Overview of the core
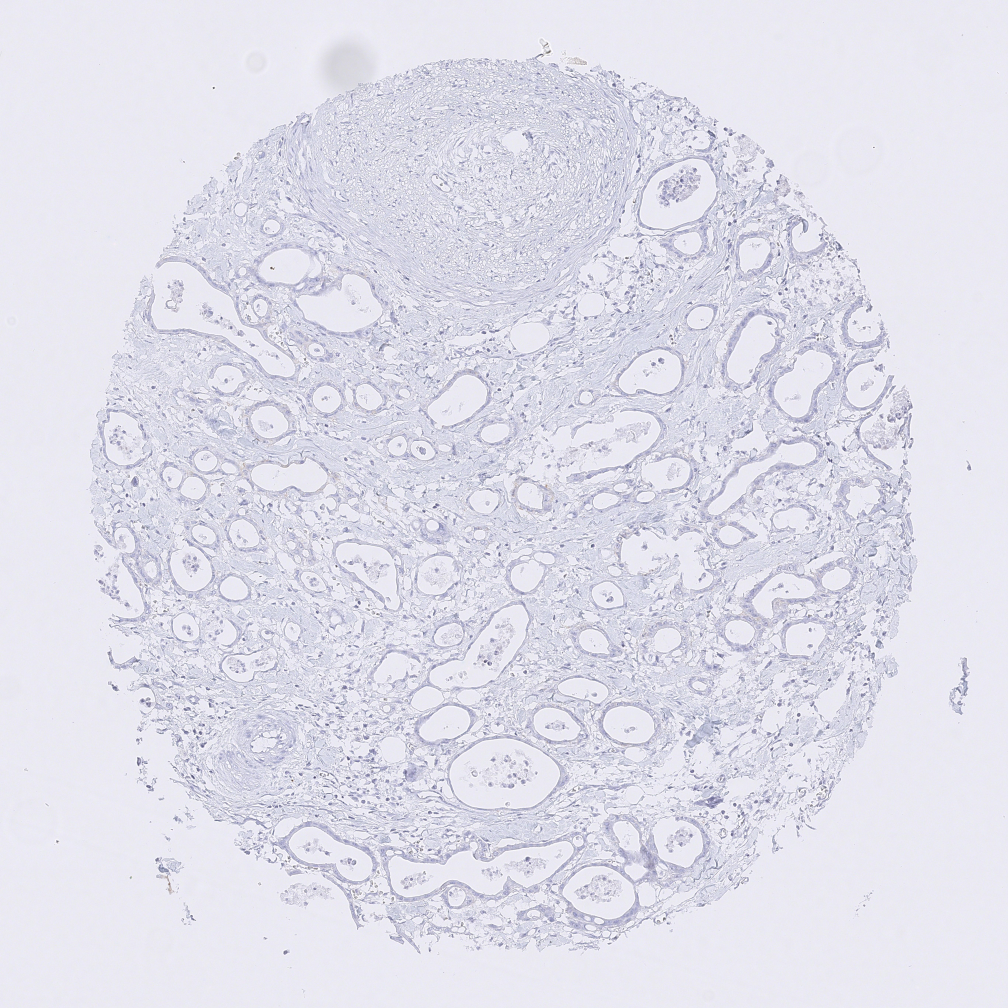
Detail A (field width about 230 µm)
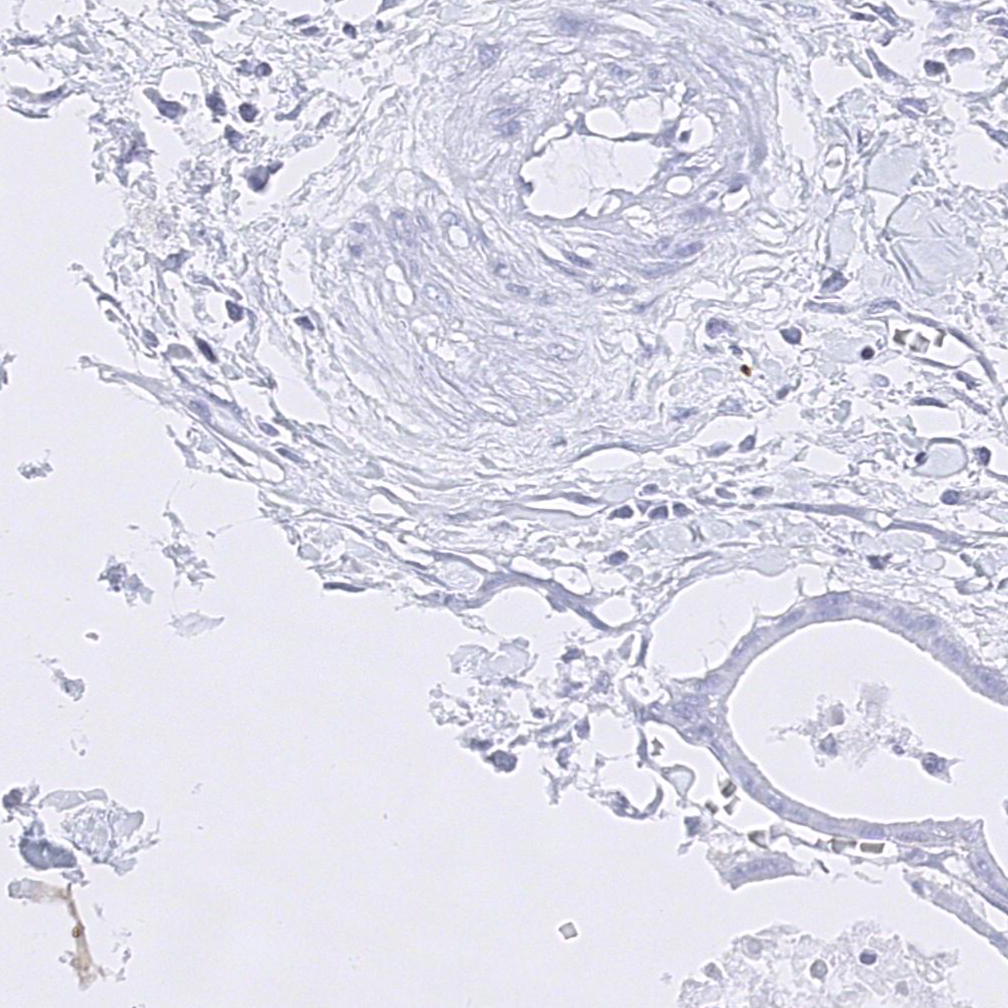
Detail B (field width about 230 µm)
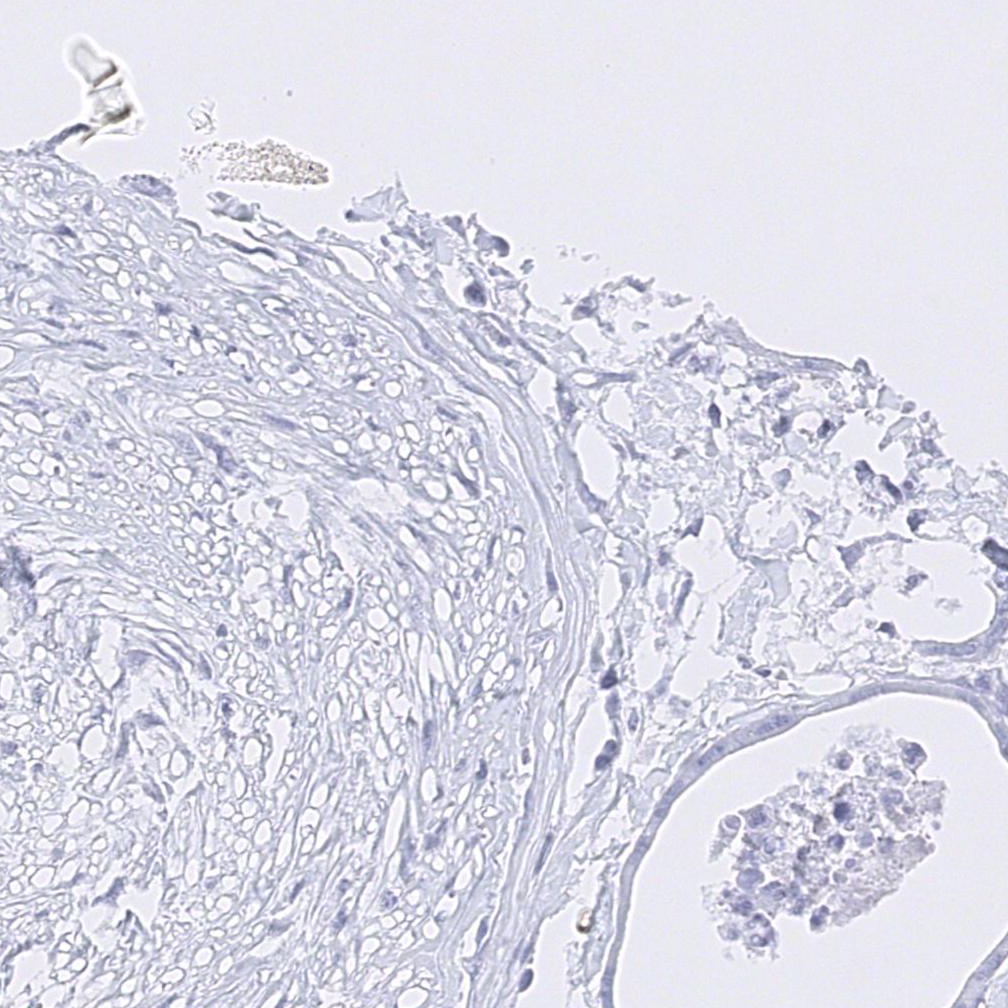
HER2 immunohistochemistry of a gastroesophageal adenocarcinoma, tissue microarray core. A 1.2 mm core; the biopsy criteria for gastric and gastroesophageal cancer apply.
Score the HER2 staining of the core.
HER2 score: 0, negative. This score means no membrane staining, or staining in fewer than 5 tumor cells.